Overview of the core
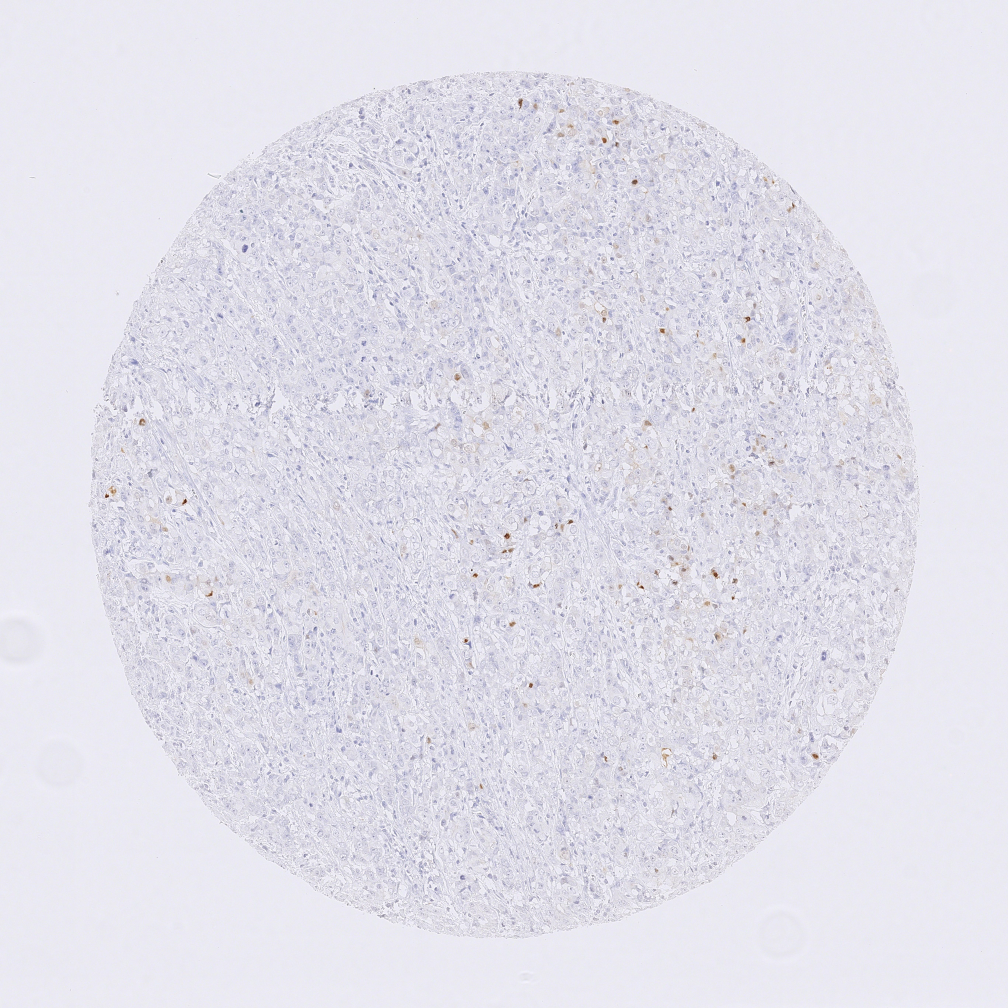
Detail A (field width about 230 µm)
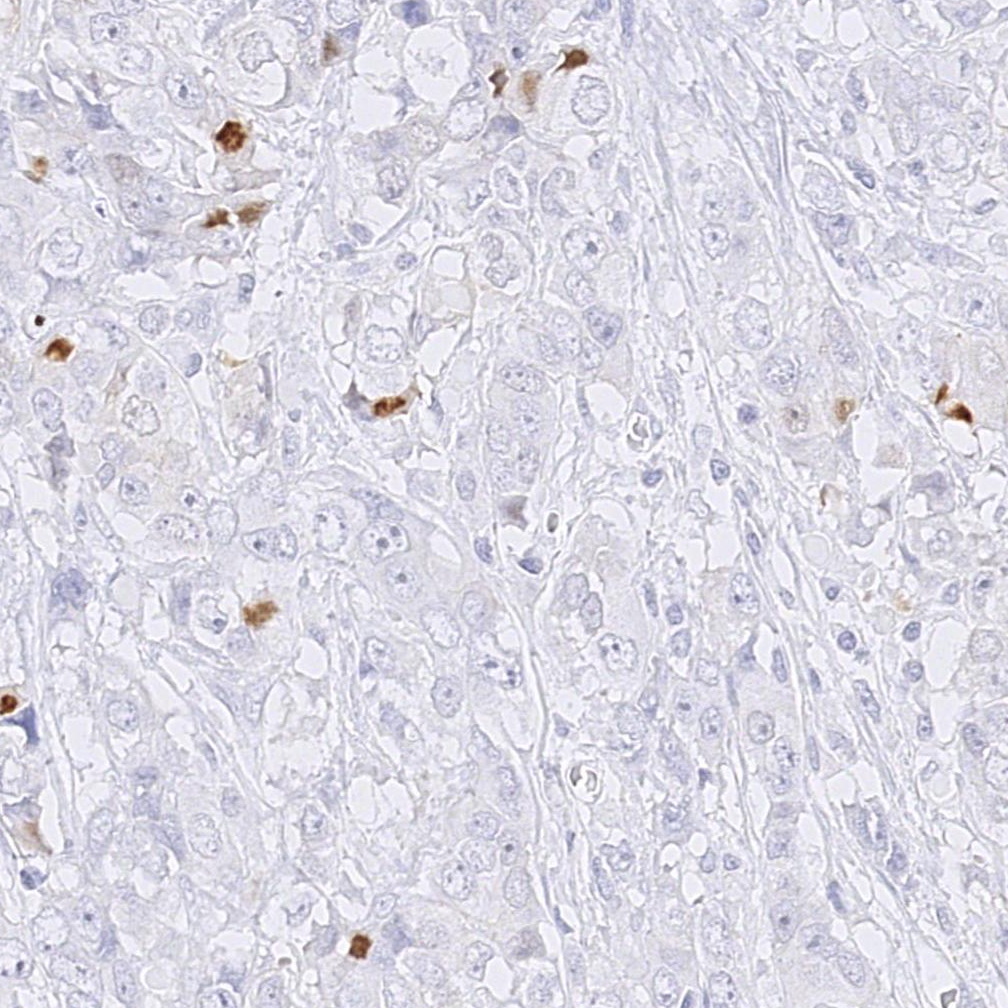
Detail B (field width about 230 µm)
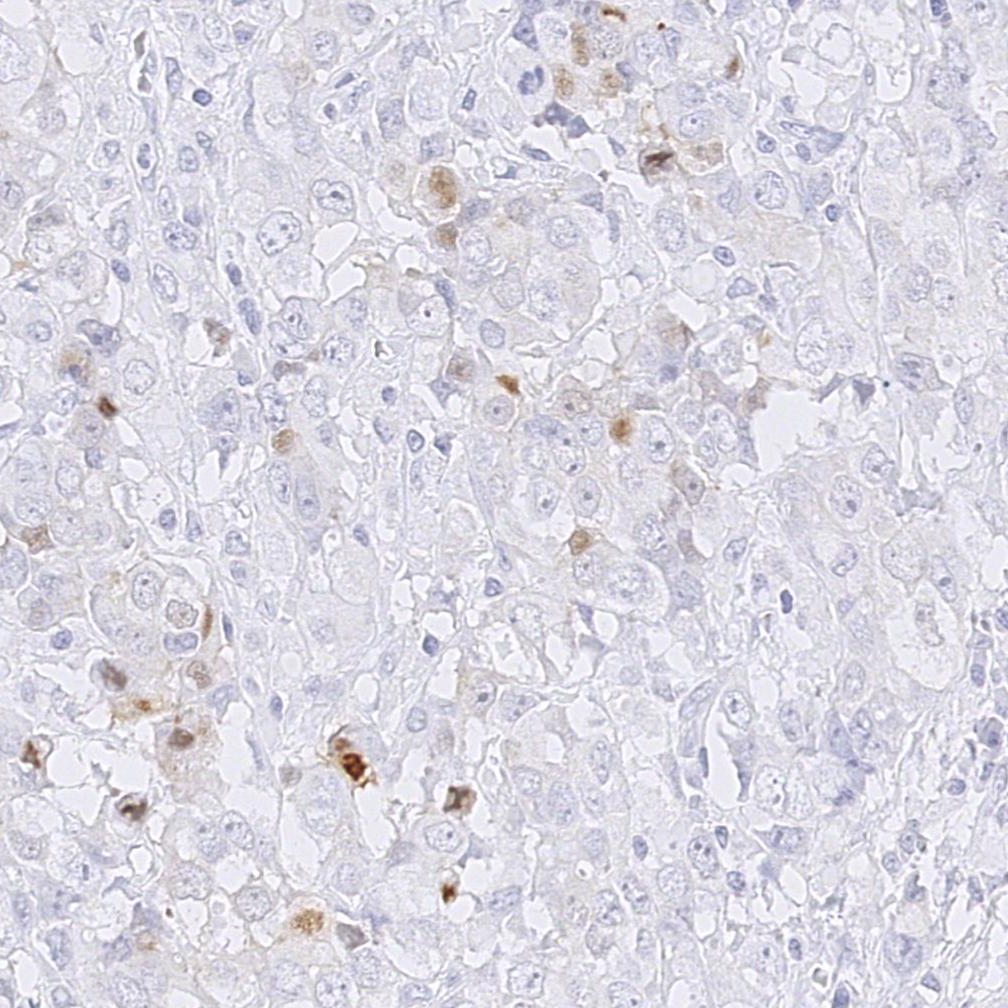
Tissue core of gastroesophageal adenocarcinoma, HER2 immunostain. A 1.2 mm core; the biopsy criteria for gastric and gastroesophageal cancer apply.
HER2 IHC score: 0
Interpretation: negative